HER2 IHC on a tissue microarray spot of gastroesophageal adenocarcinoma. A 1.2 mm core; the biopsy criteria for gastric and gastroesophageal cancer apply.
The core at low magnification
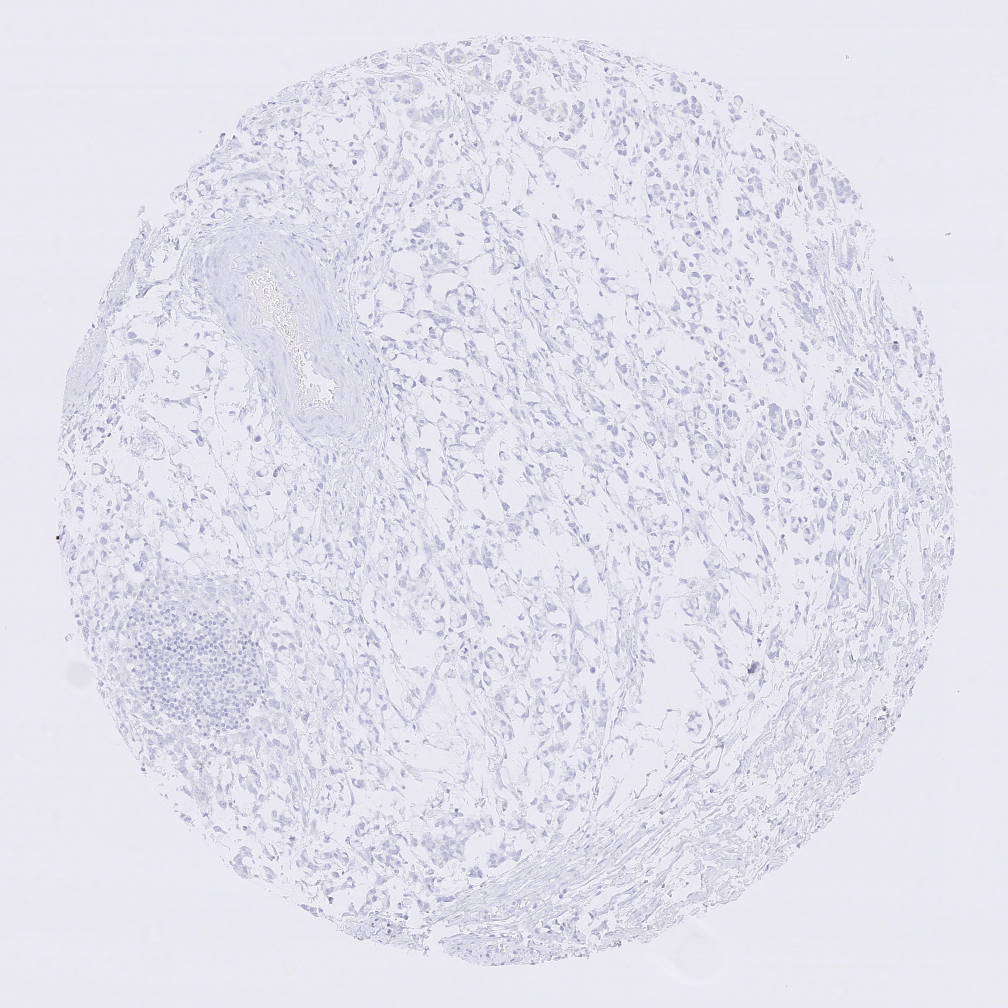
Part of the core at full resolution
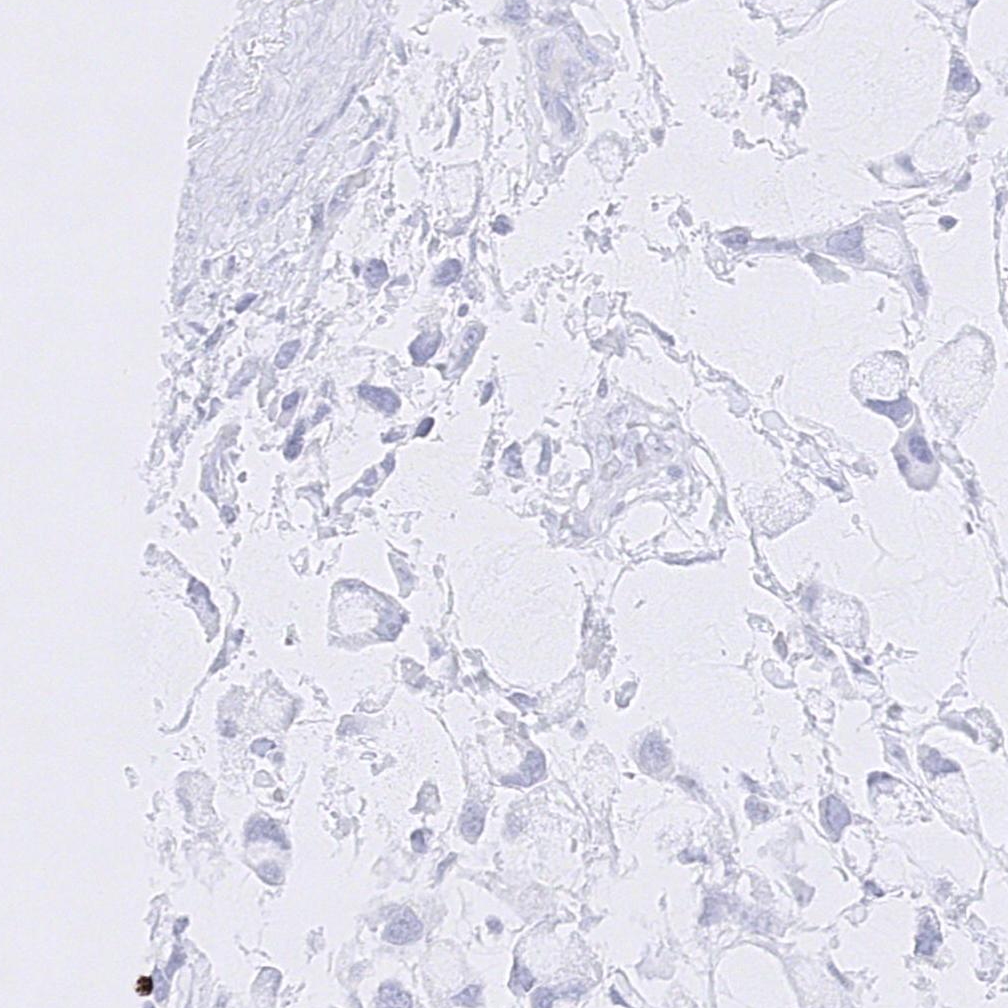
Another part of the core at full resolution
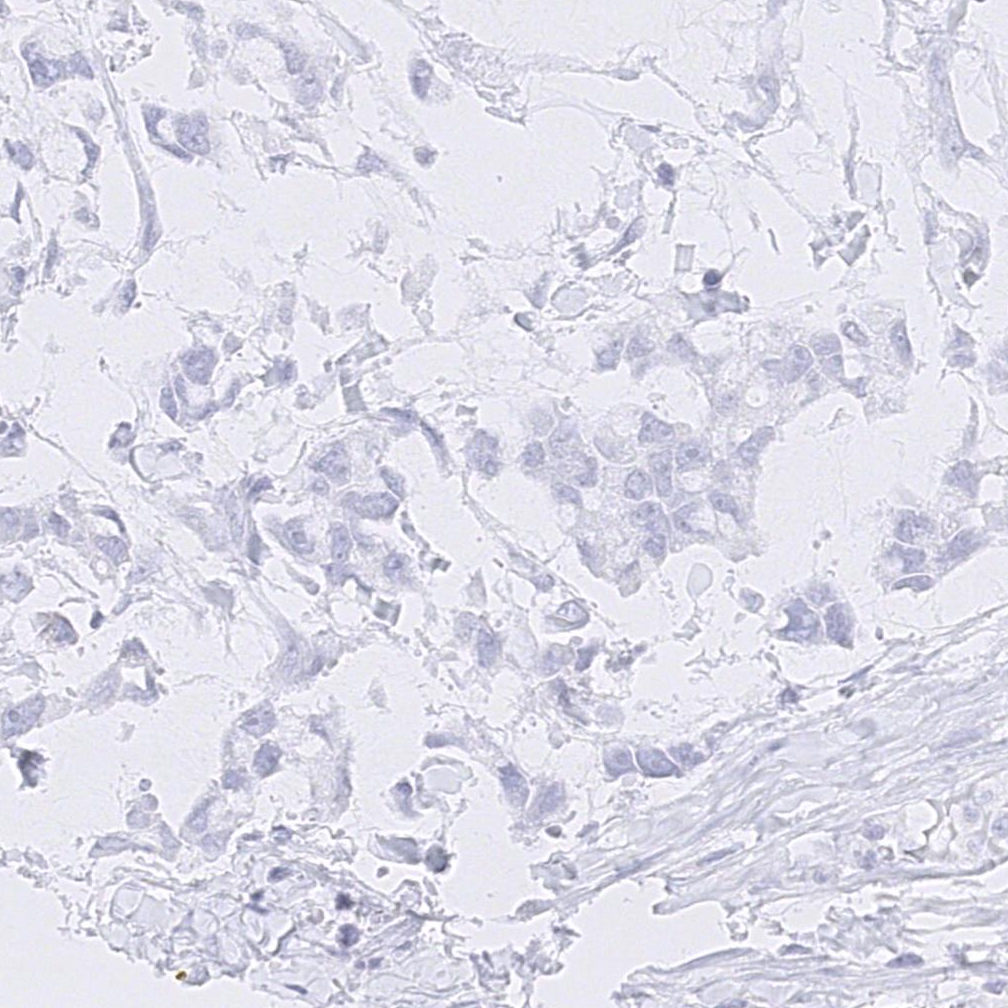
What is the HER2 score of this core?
Score 0, which is negative.